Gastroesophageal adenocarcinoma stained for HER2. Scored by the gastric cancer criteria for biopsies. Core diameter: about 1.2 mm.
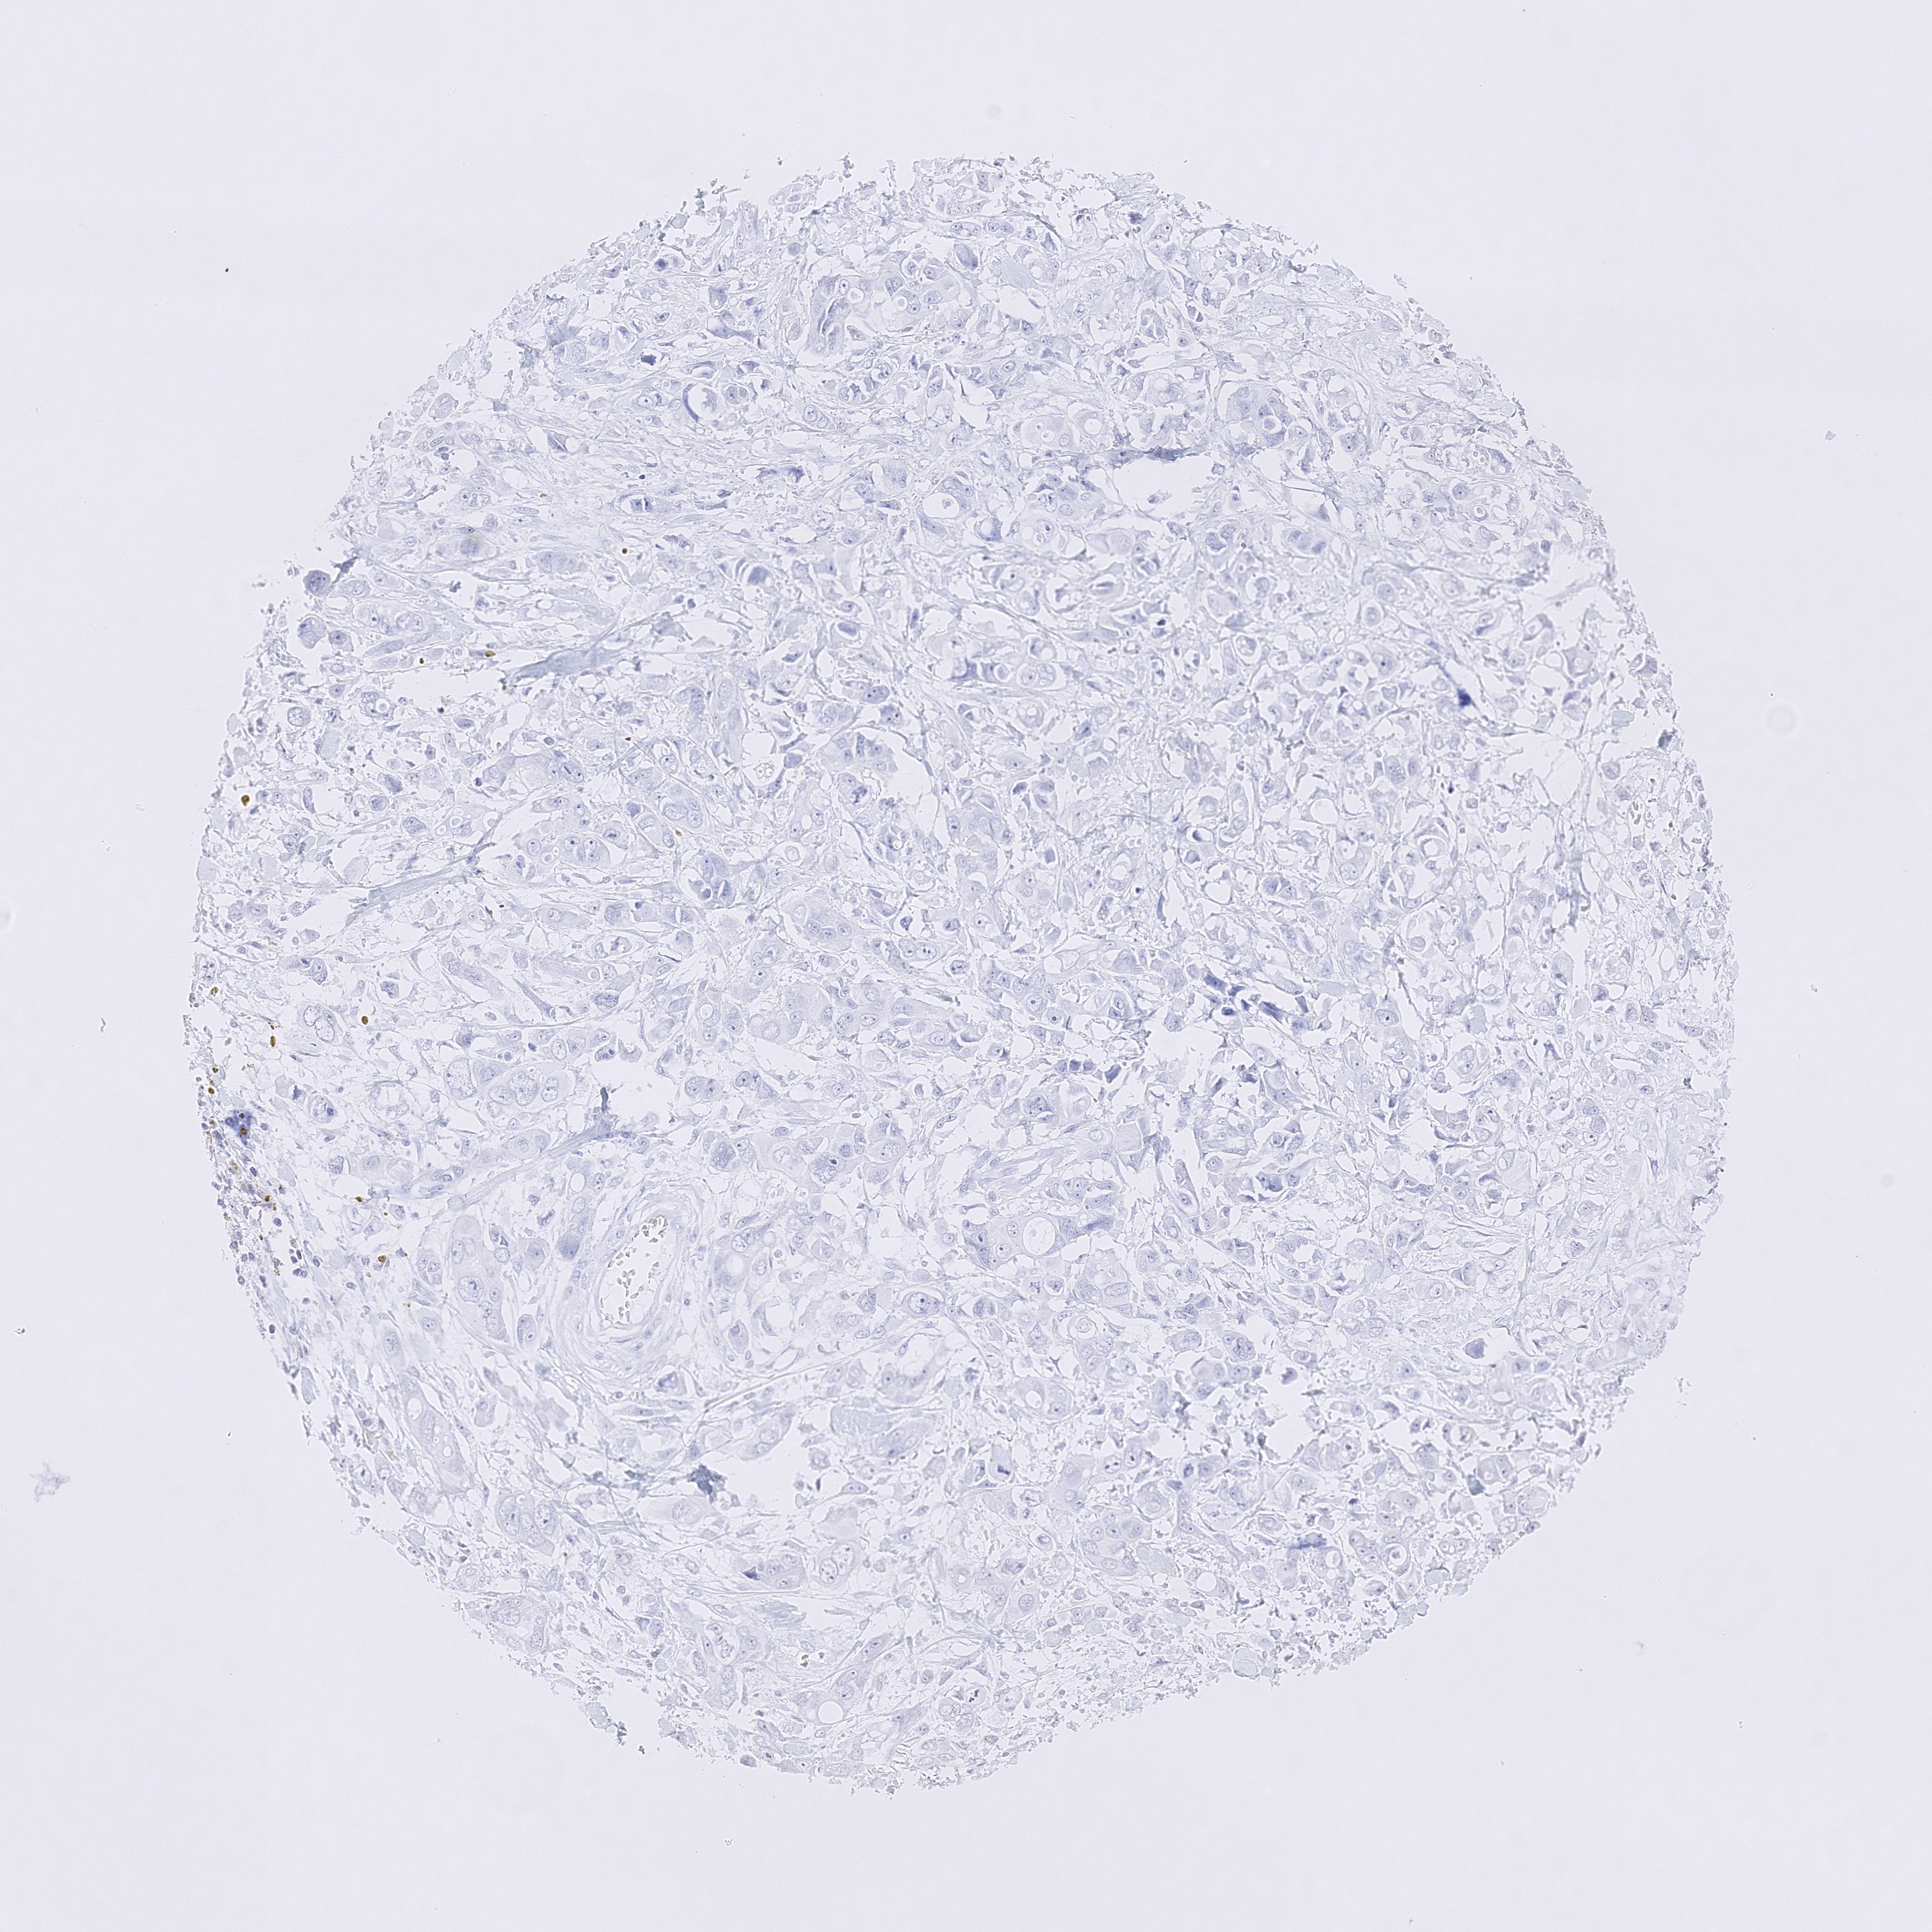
HER2 IHC score: 0, negative. This score means no group of 5 or more tumor cells with membrane staining.